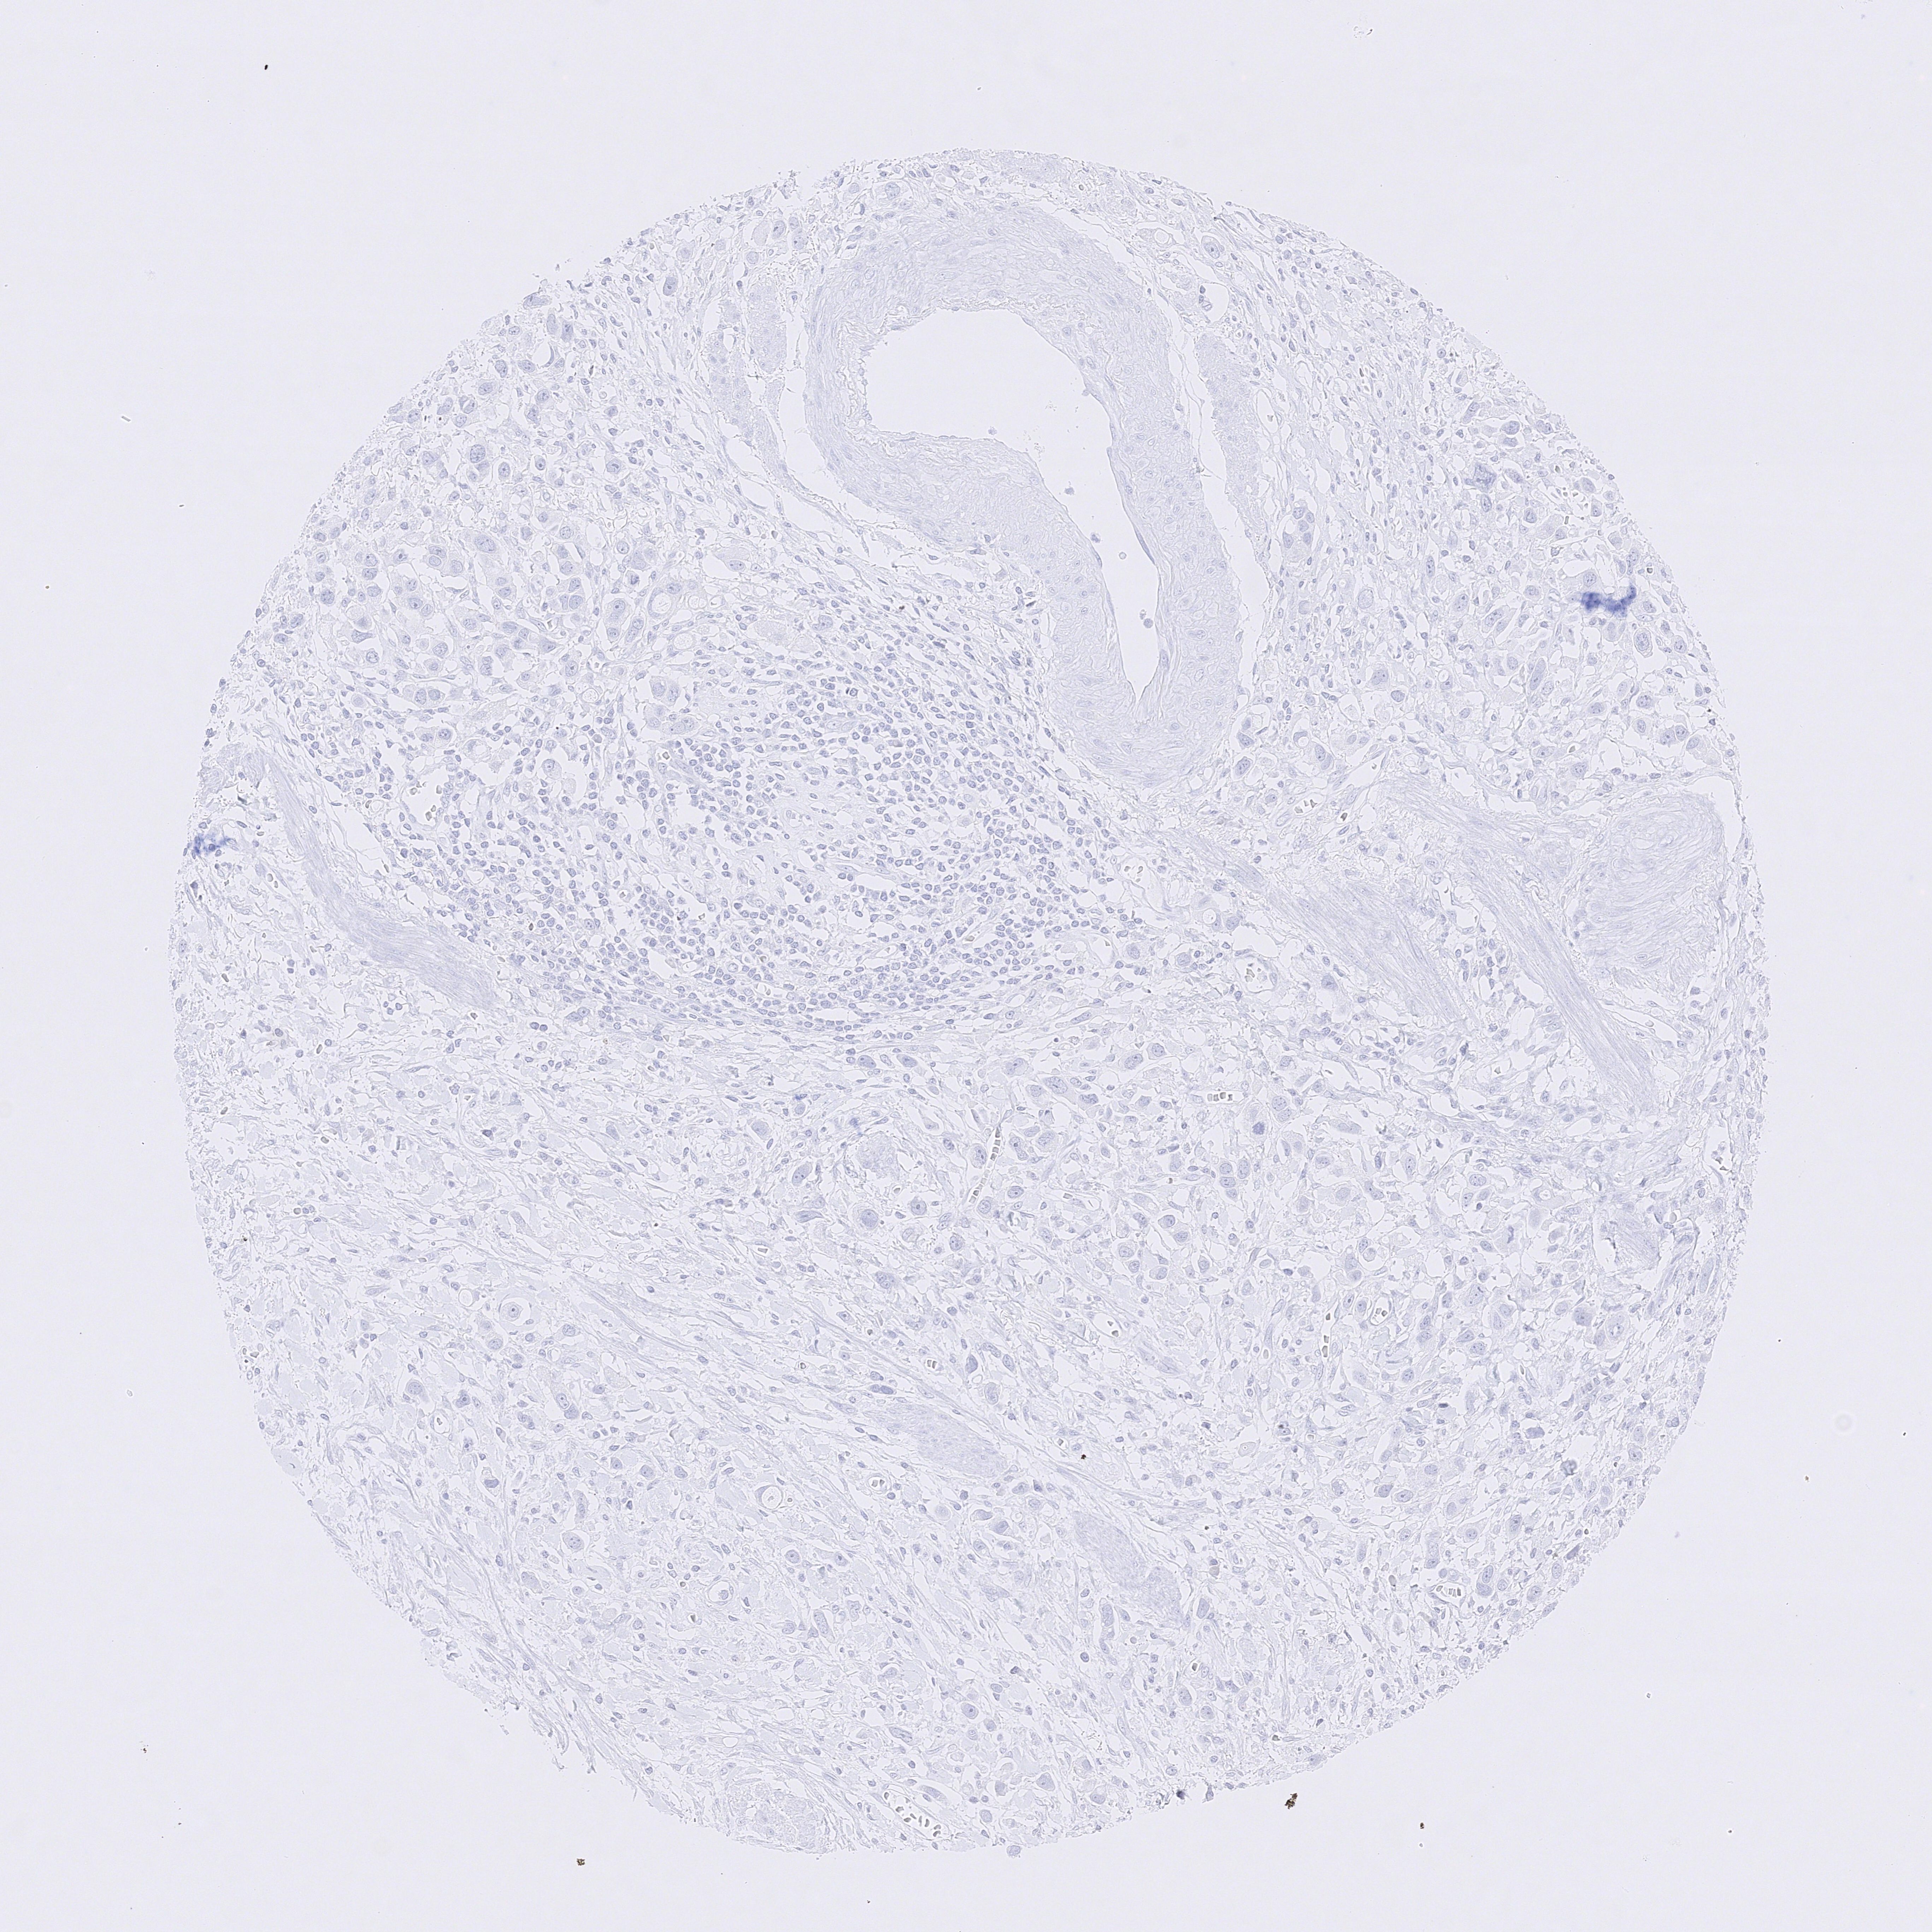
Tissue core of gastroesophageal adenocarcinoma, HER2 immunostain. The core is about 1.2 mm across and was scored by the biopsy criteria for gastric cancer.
IHC score: 0
Interpretation: negative